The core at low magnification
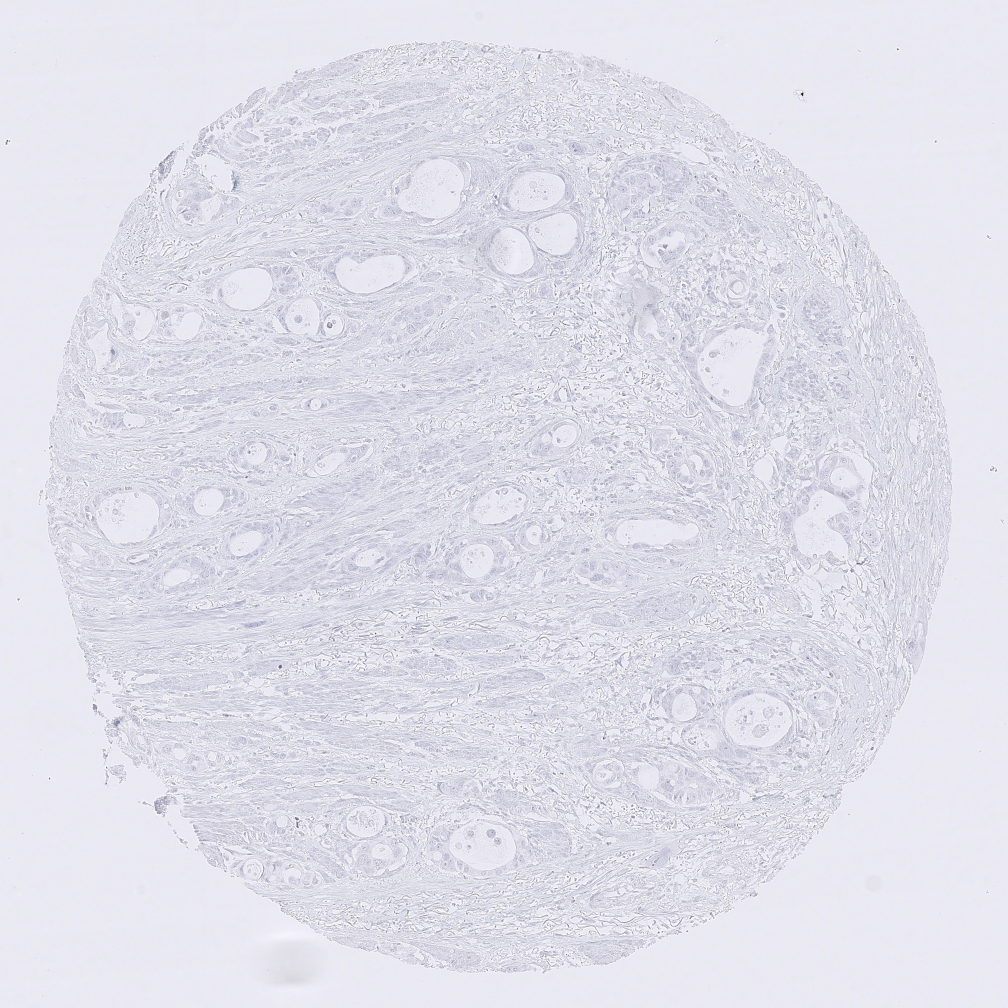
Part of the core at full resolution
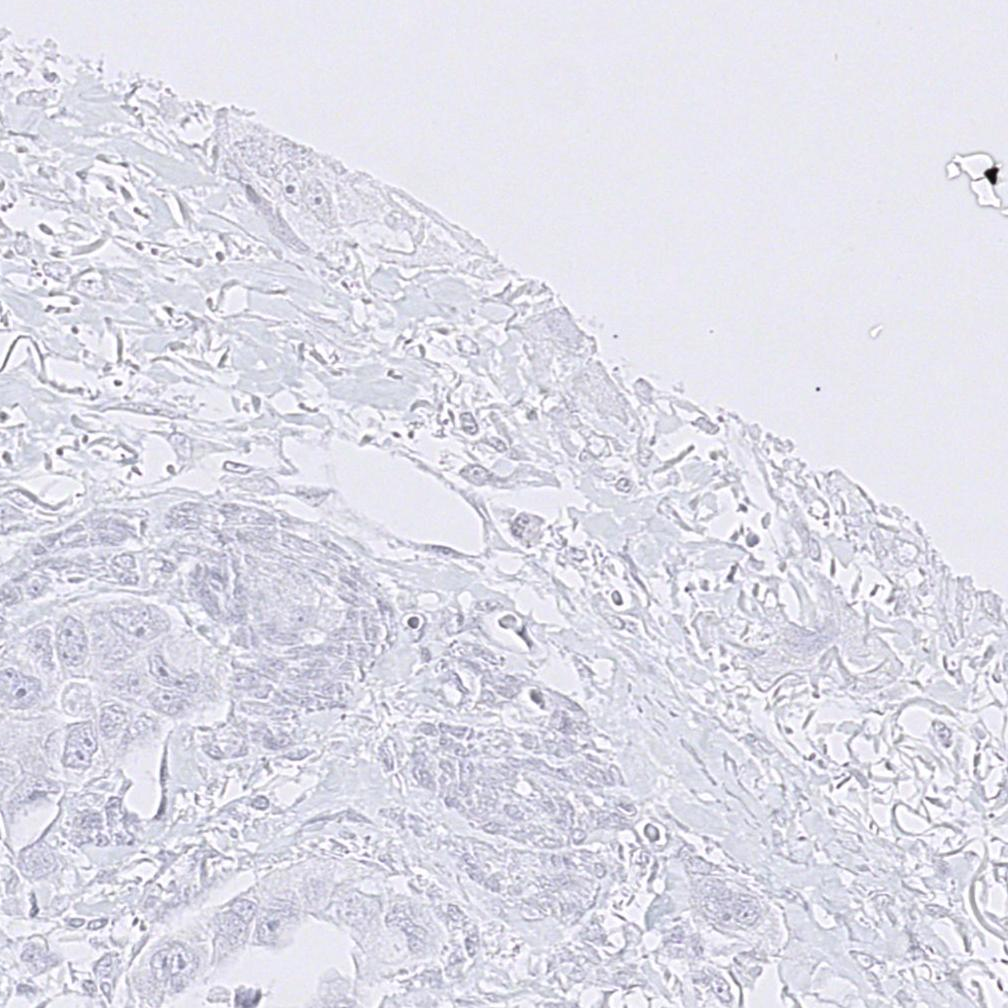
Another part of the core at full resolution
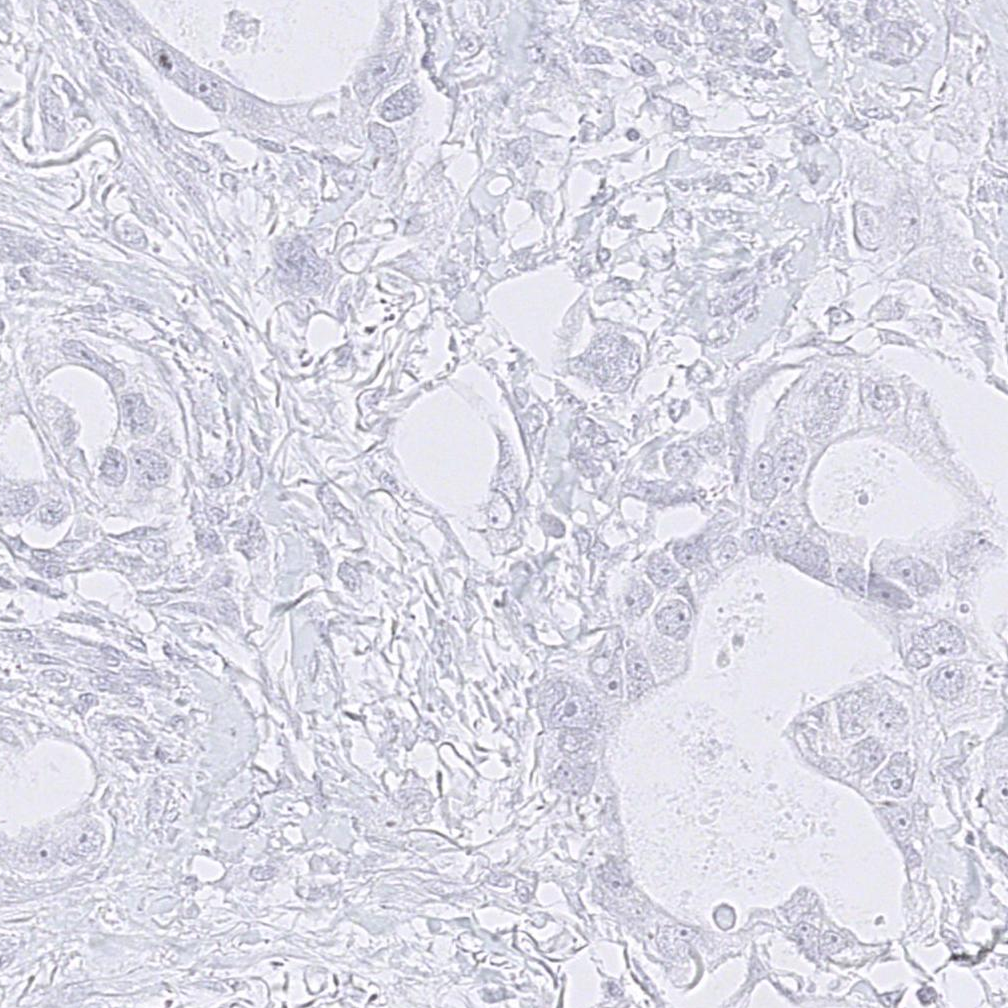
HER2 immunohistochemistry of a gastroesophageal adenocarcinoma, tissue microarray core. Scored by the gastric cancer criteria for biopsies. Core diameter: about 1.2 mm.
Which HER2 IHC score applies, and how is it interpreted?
Negative for HER2 by immunohistochemistry (score 0).